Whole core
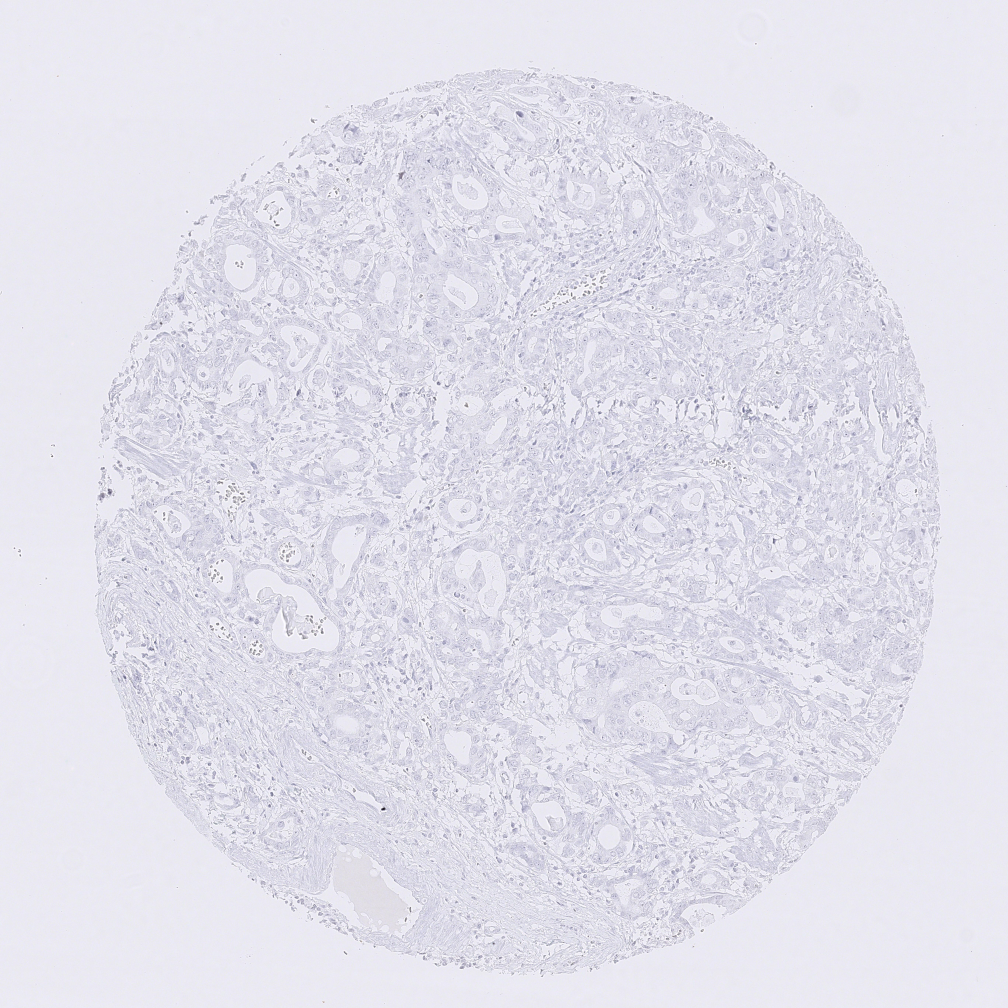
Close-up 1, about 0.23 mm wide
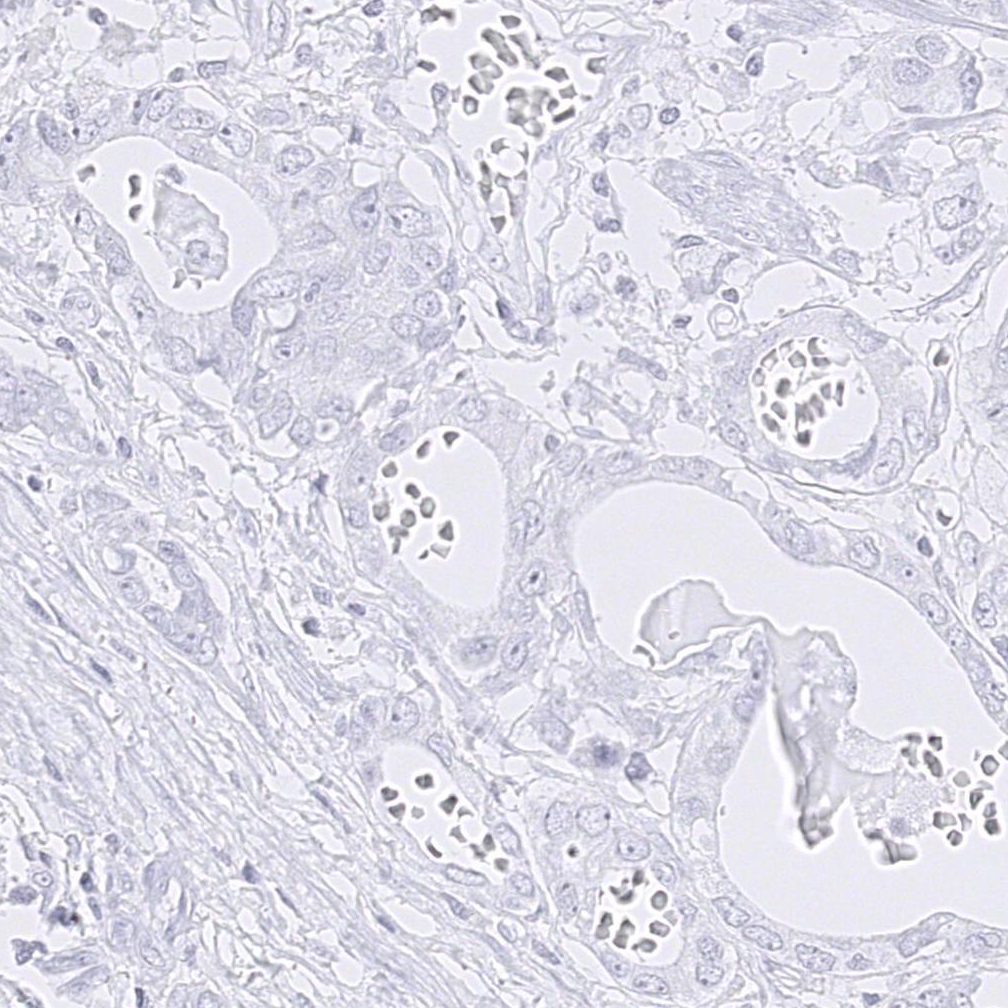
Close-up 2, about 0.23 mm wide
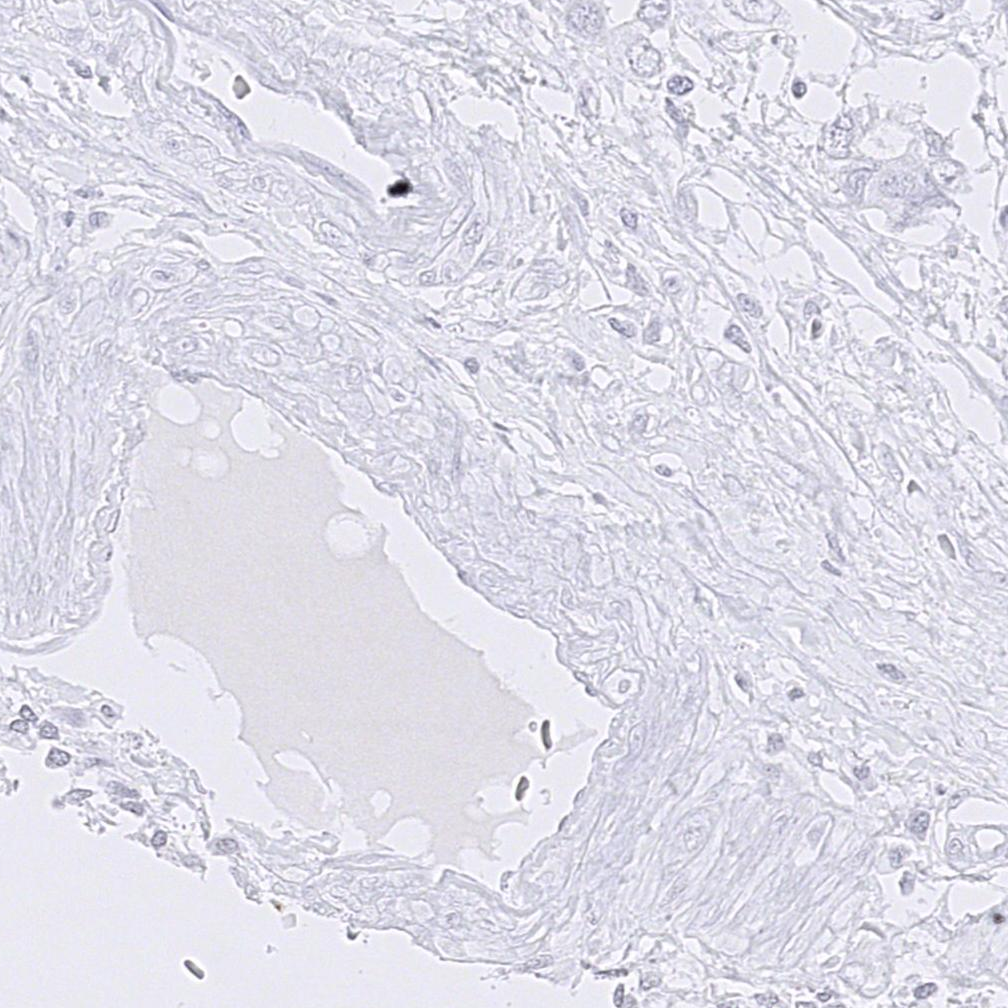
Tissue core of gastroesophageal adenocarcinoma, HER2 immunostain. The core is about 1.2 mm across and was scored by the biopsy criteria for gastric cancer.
Score 0, which is negative.